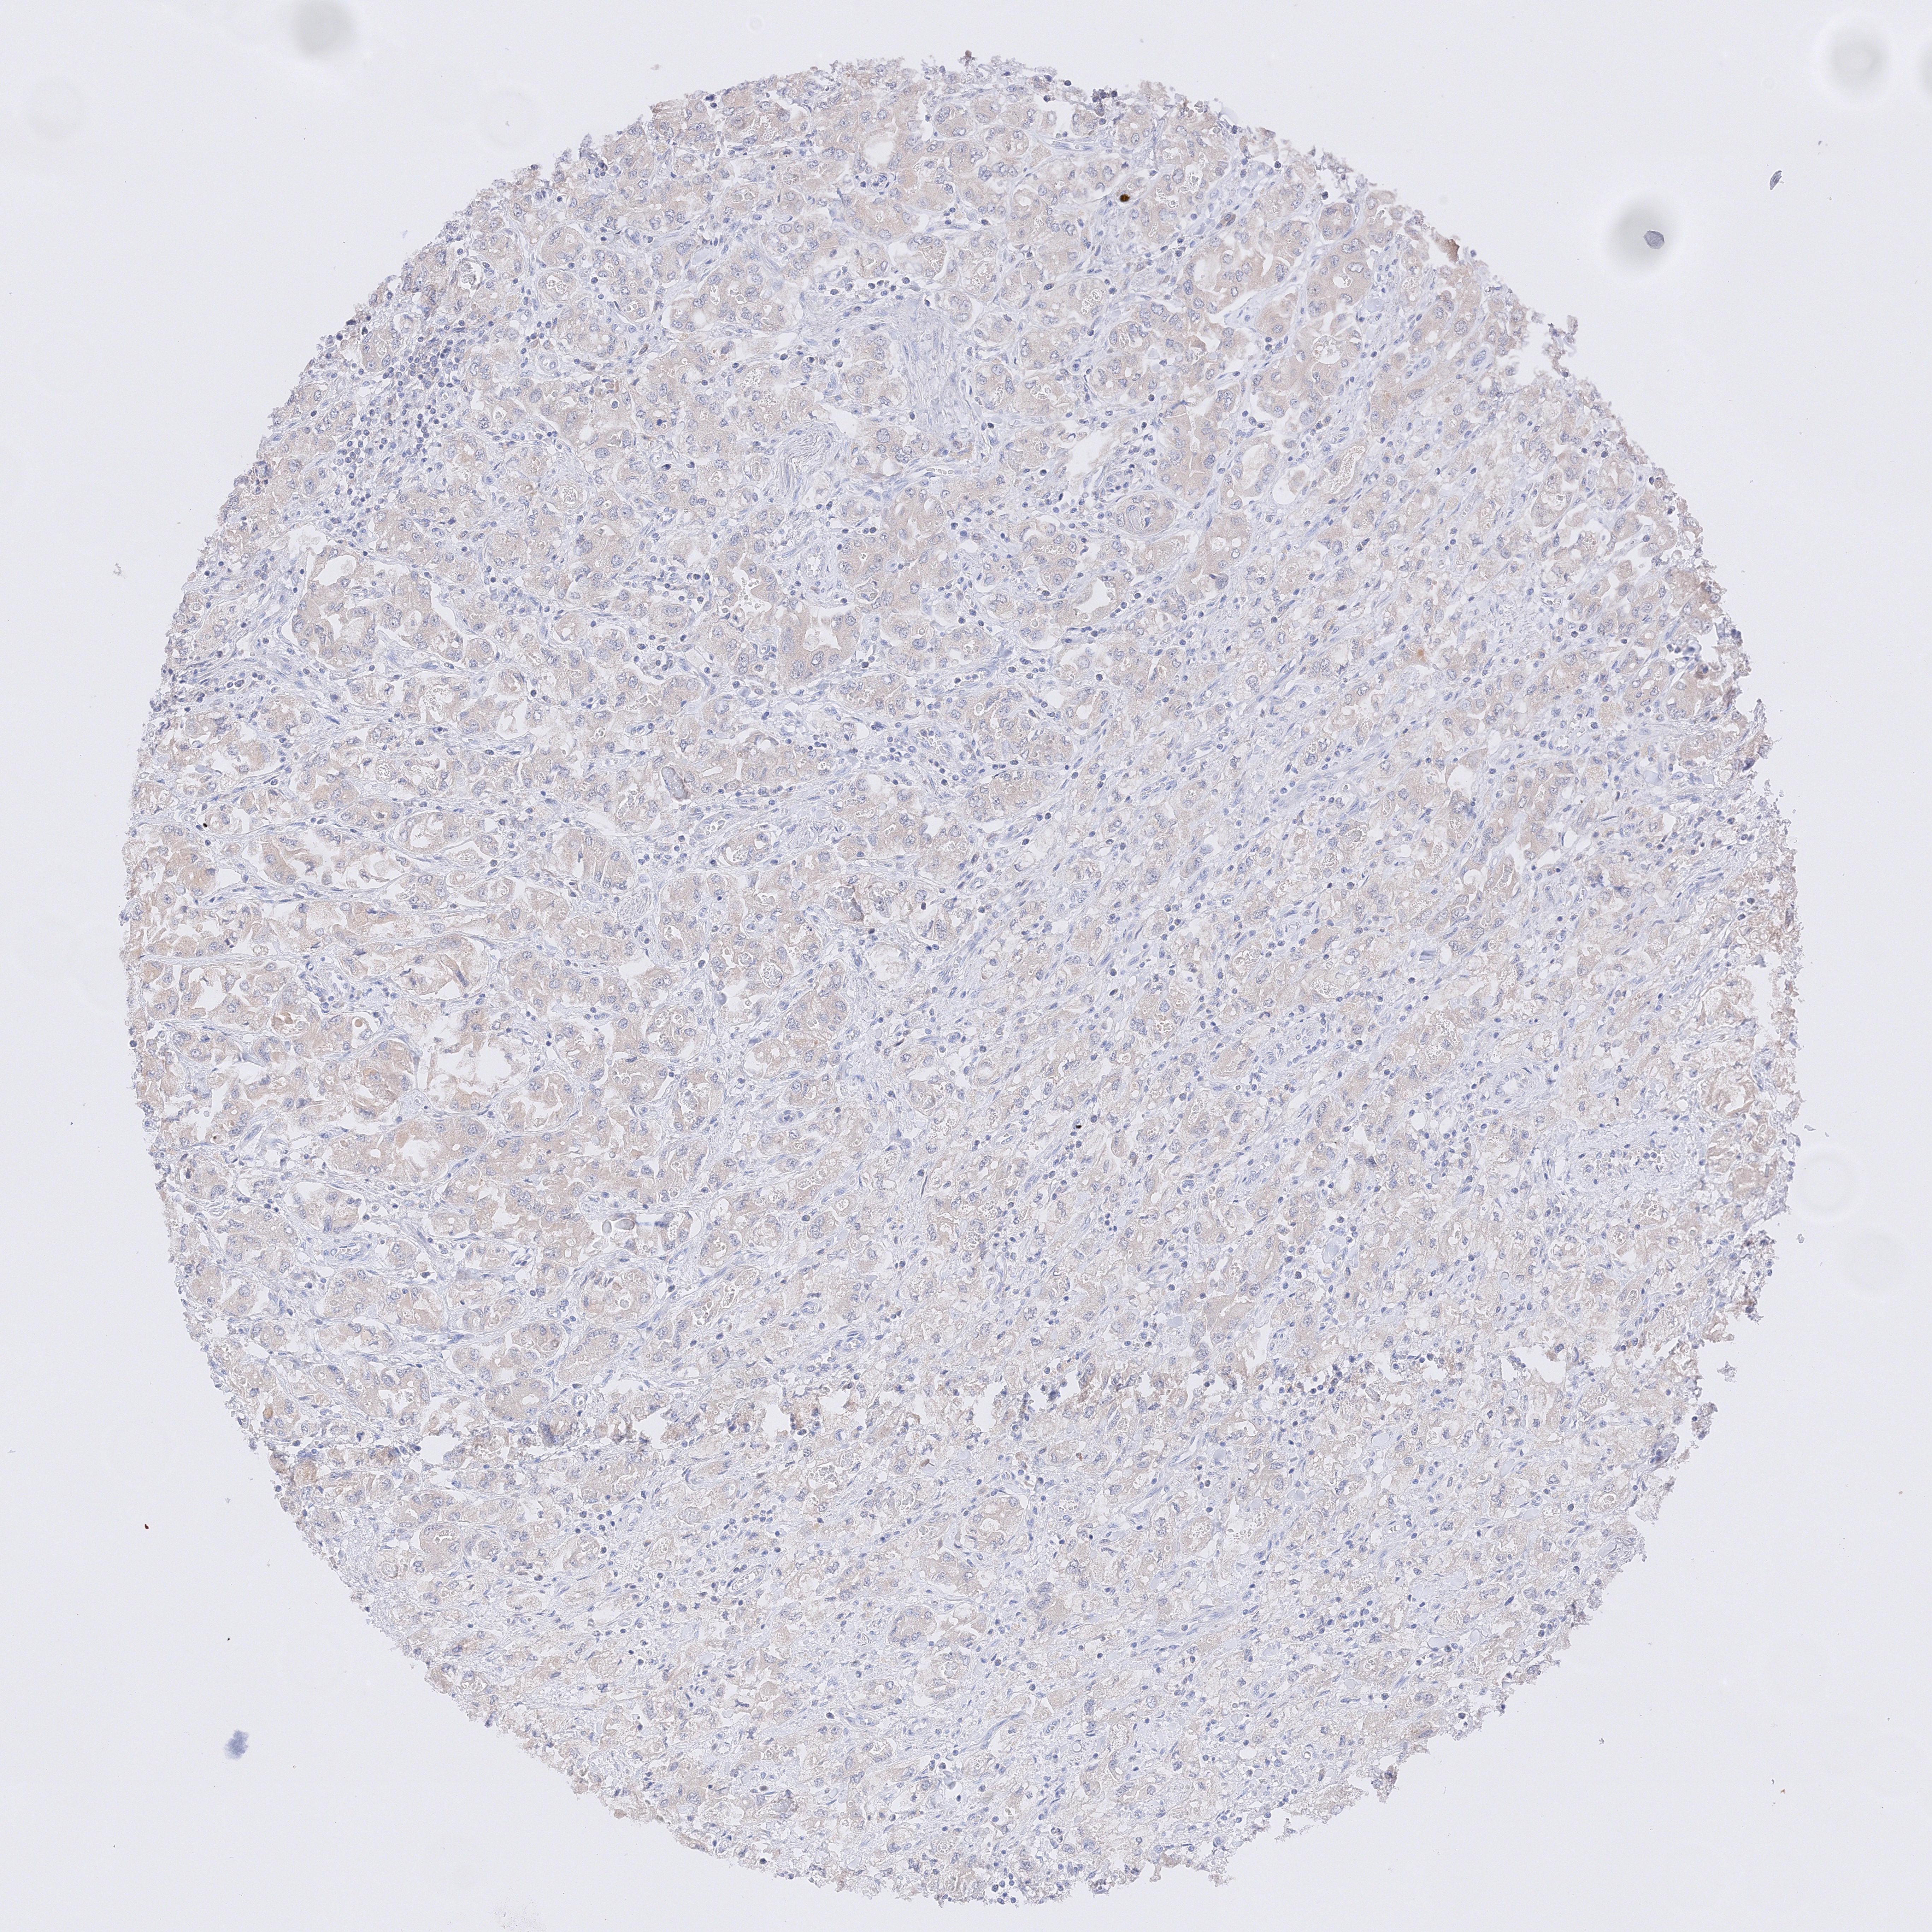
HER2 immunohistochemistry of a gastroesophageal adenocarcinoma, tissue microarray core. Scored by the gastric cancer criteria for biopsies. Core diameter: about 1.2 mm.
This core's HER2 status is negative.